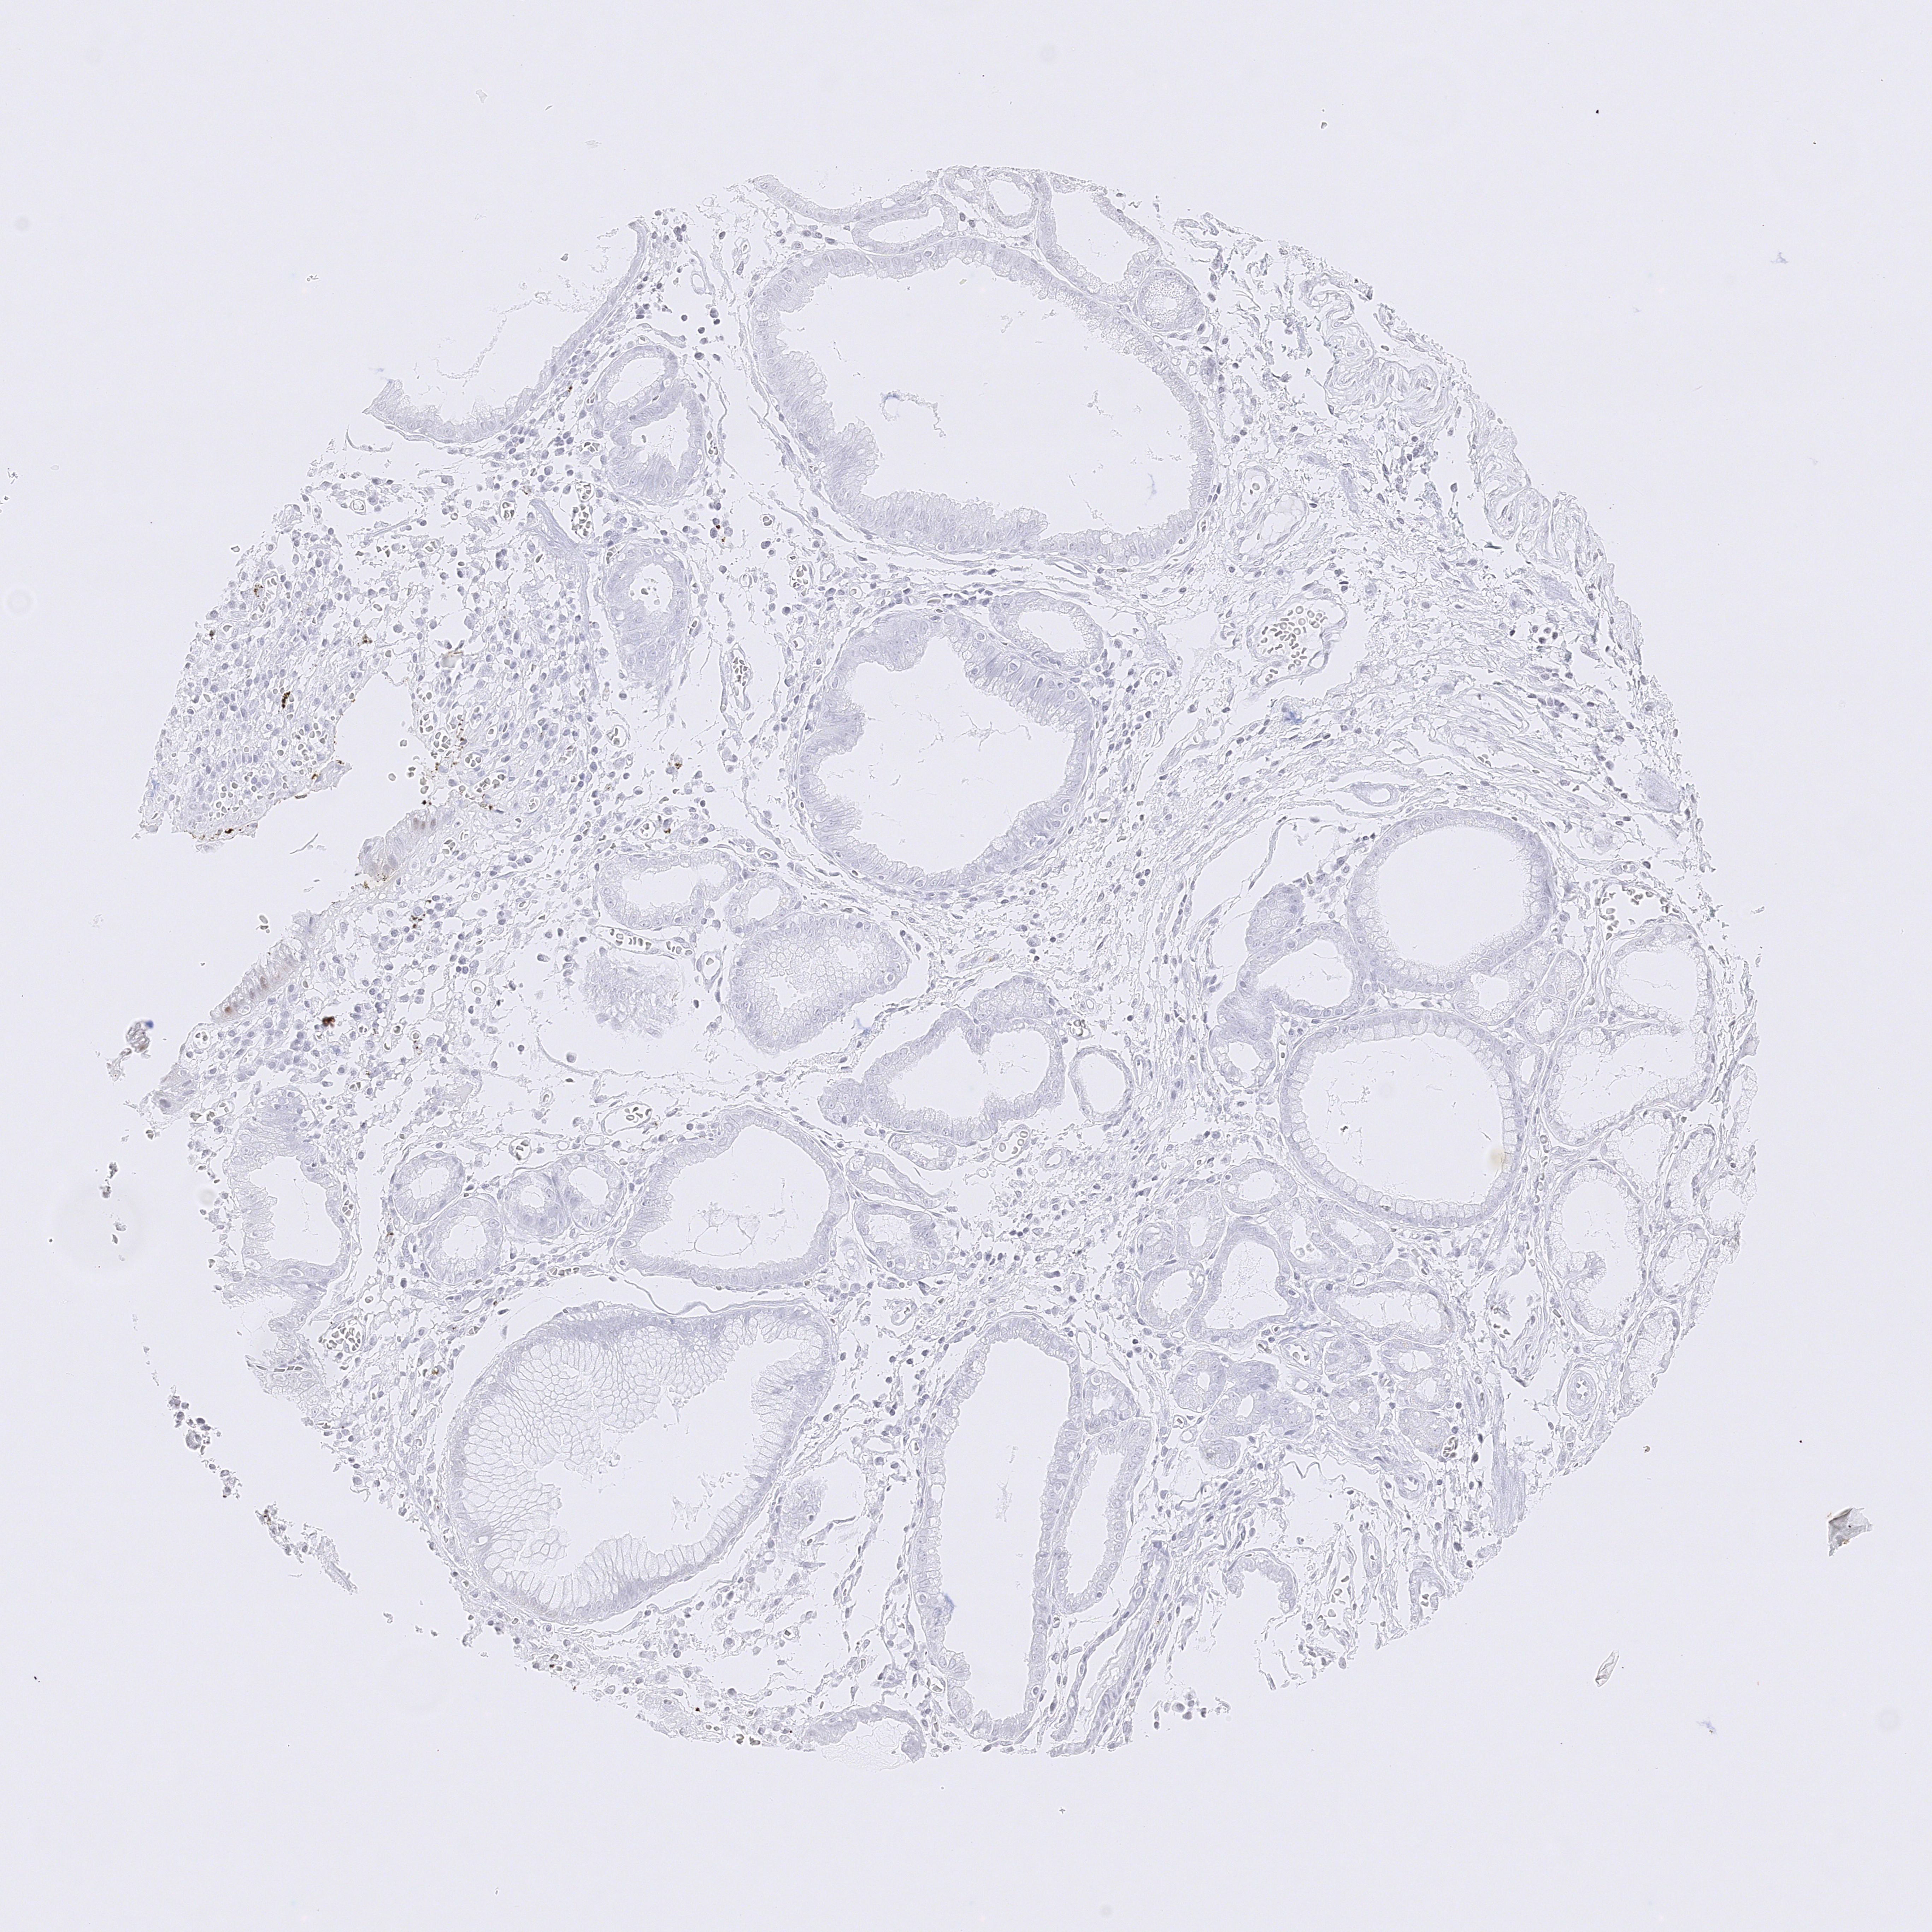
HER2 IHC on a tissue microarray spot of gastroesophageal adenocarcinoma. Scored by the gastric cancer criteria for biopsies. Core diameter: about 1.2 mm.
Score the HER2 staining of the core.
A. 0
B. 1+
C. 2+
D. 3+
A. 0